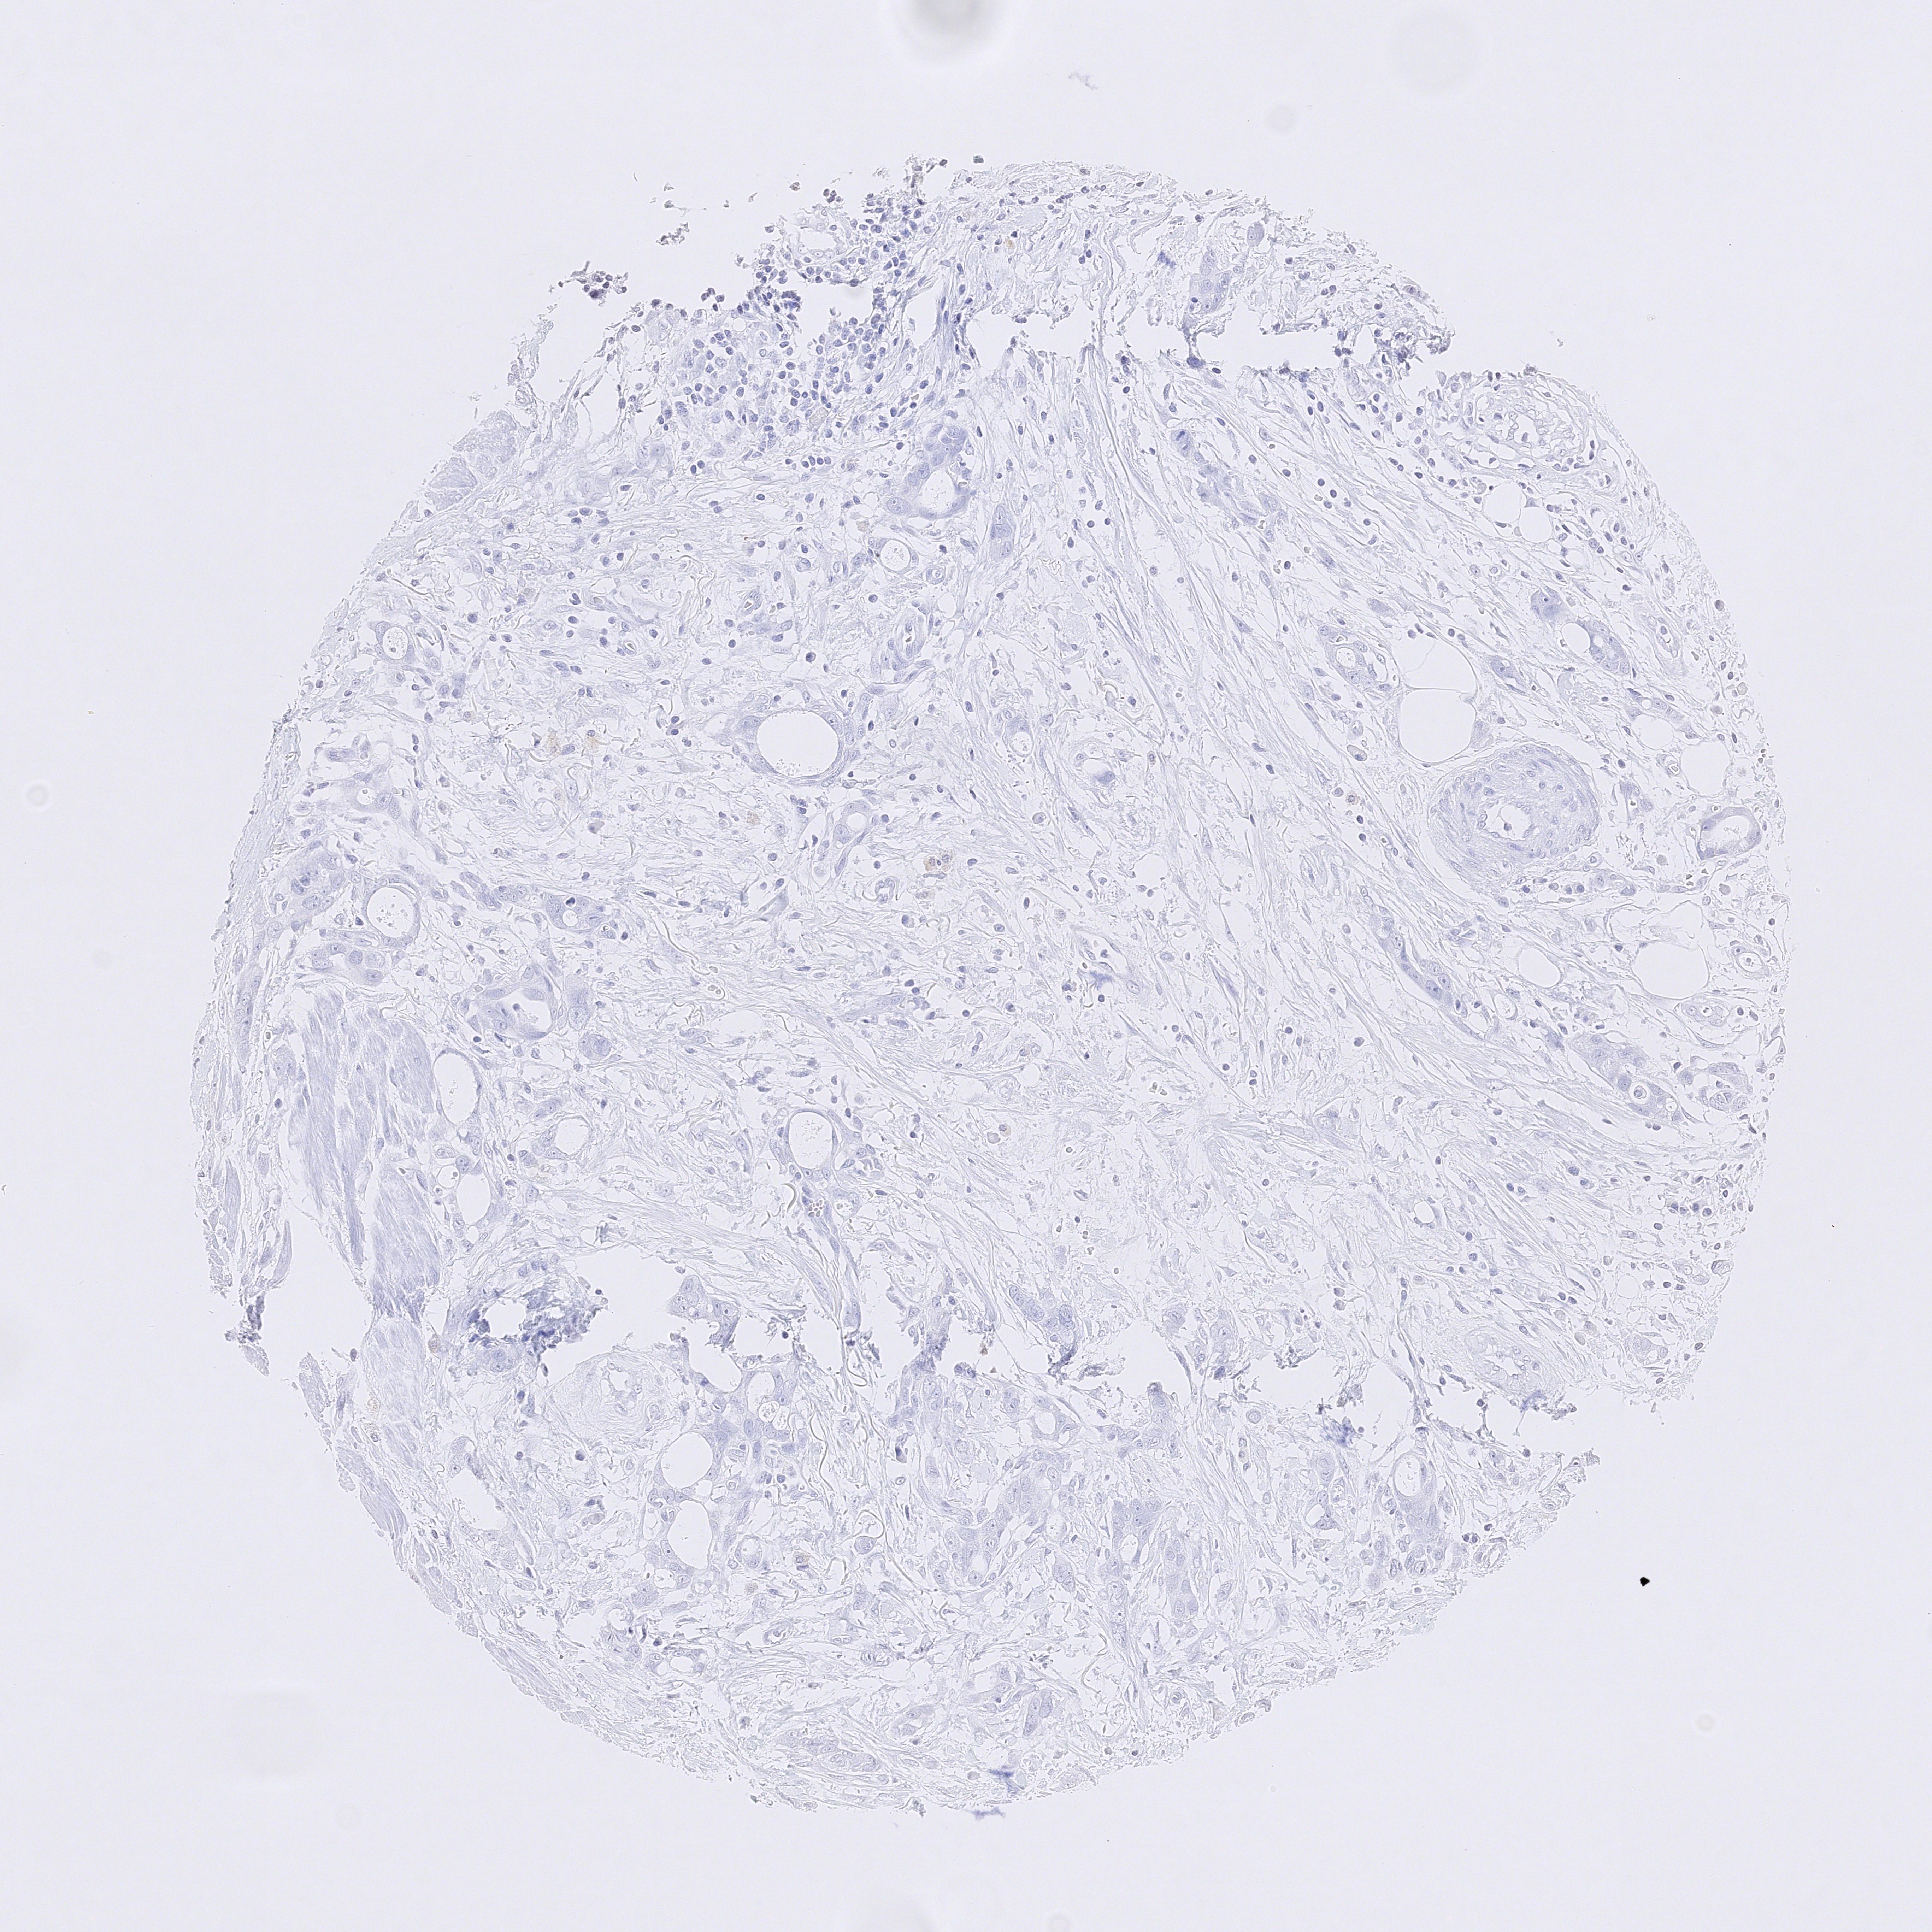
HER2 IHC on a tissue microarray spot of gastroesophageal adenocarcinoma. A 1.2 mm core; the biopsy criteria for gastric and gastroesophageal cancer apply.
HER2 score: 0
Interpretation: negative